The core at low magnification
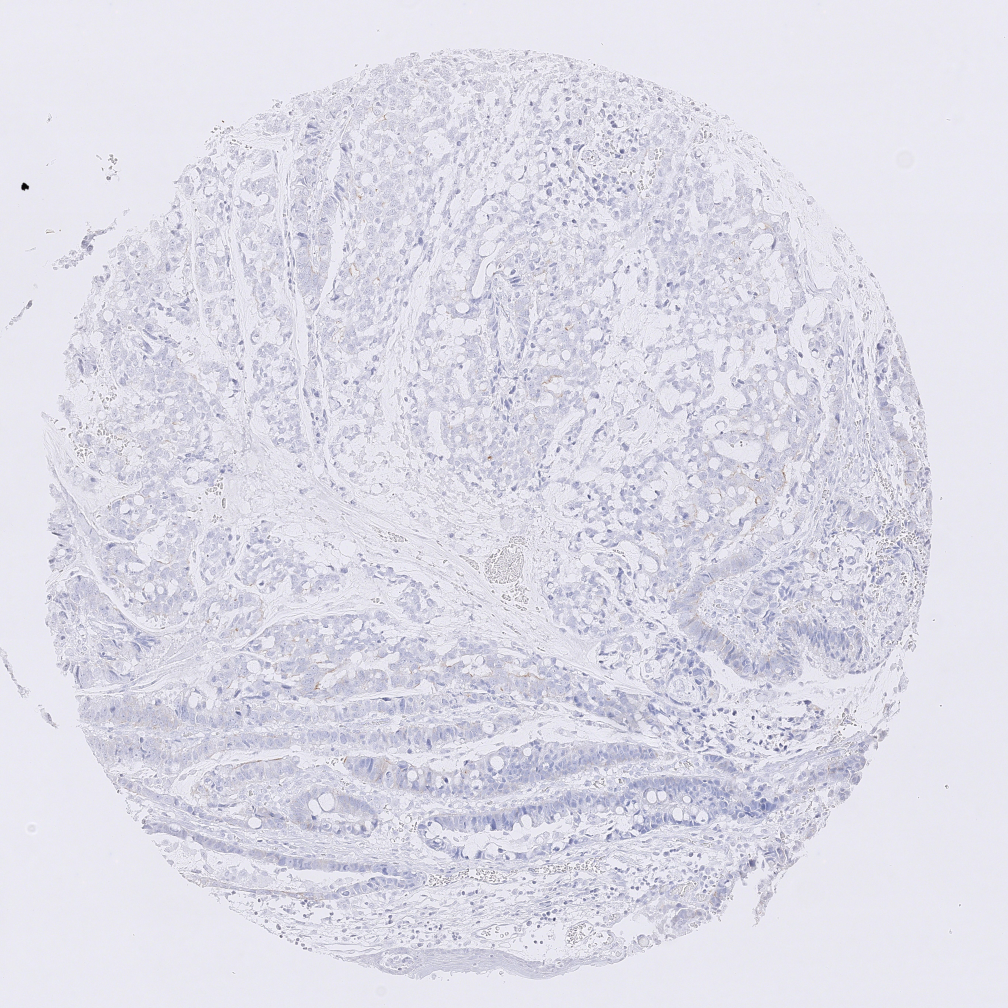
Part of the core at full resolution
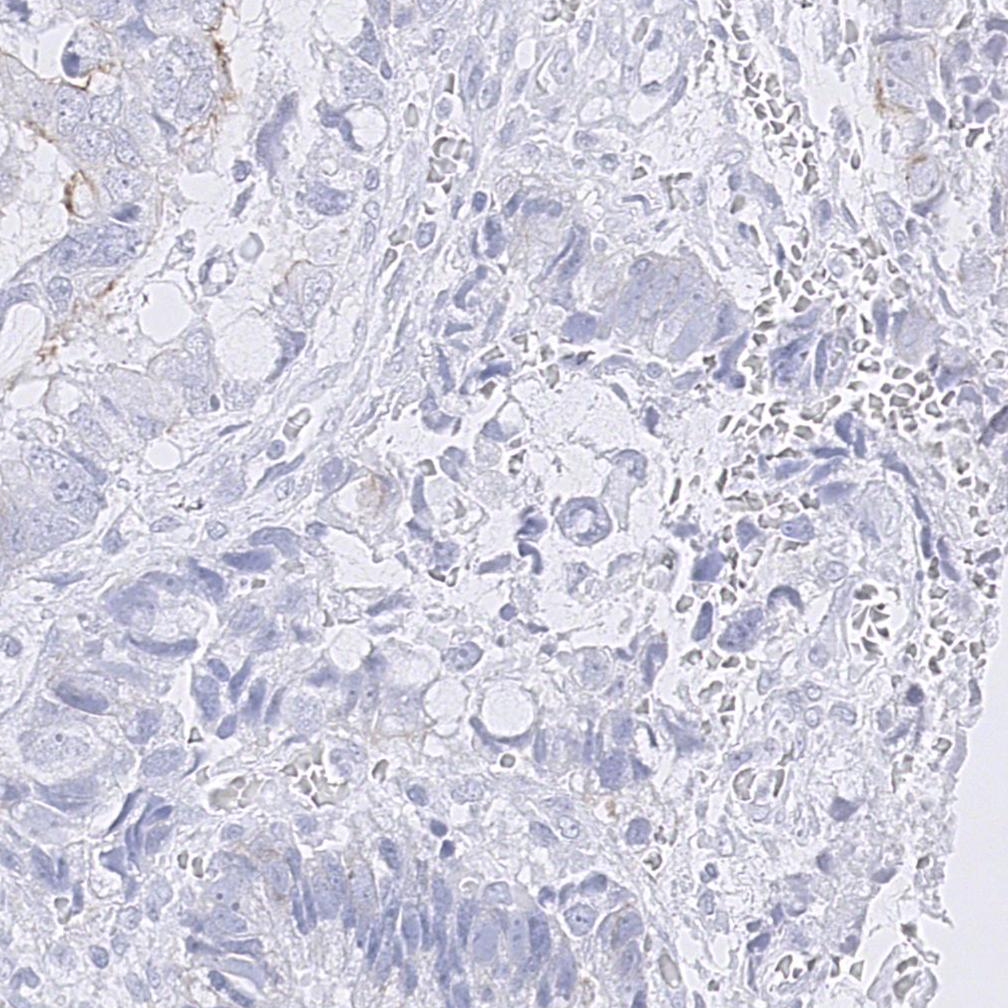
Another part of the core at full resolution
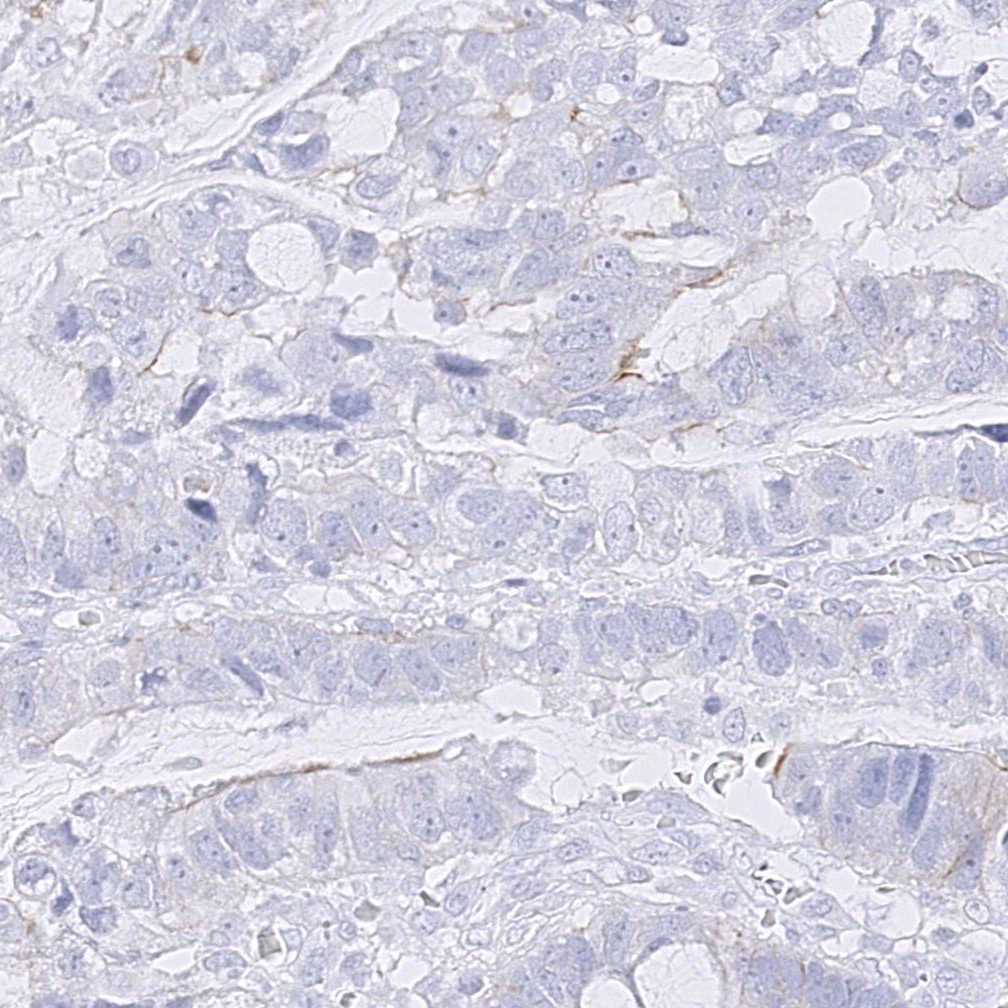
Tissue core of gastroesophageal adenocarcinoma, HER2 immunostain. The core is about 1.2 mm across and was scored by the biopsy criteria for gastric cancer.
{"her2_score": "0", "interpretation": "negative"}